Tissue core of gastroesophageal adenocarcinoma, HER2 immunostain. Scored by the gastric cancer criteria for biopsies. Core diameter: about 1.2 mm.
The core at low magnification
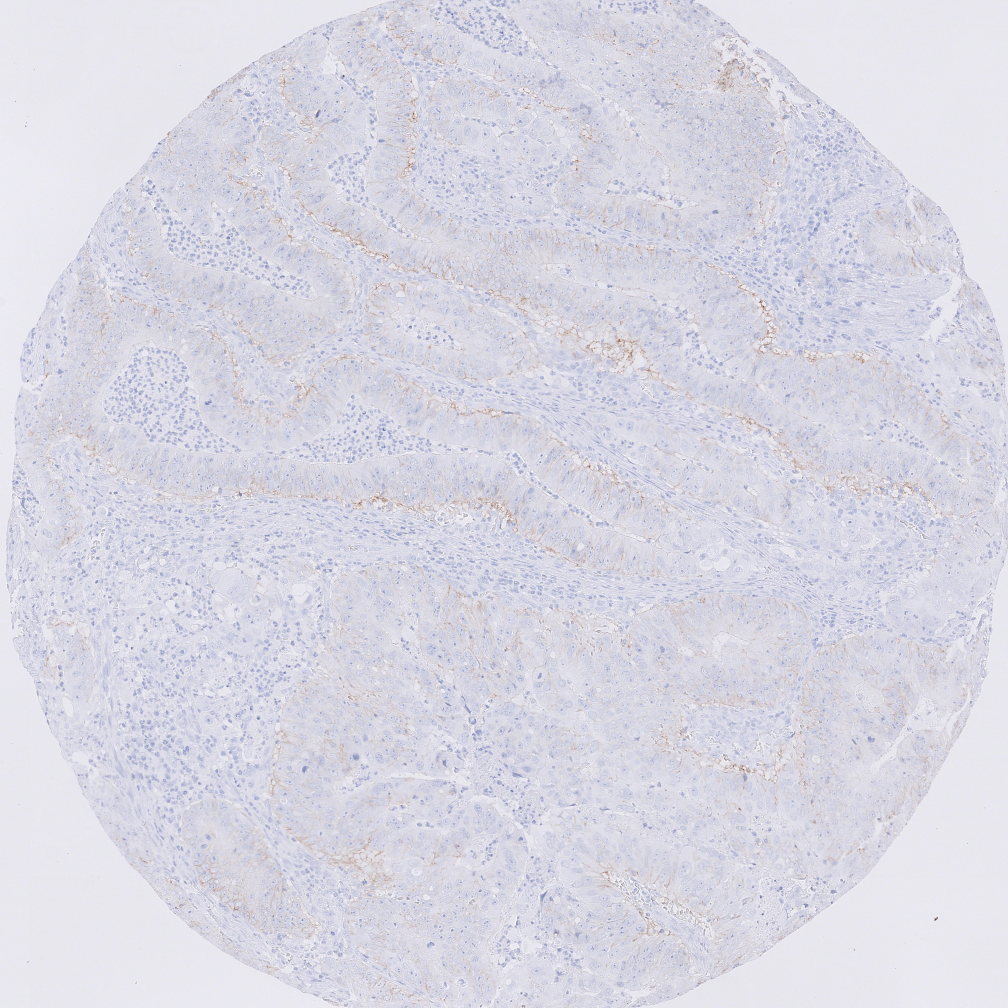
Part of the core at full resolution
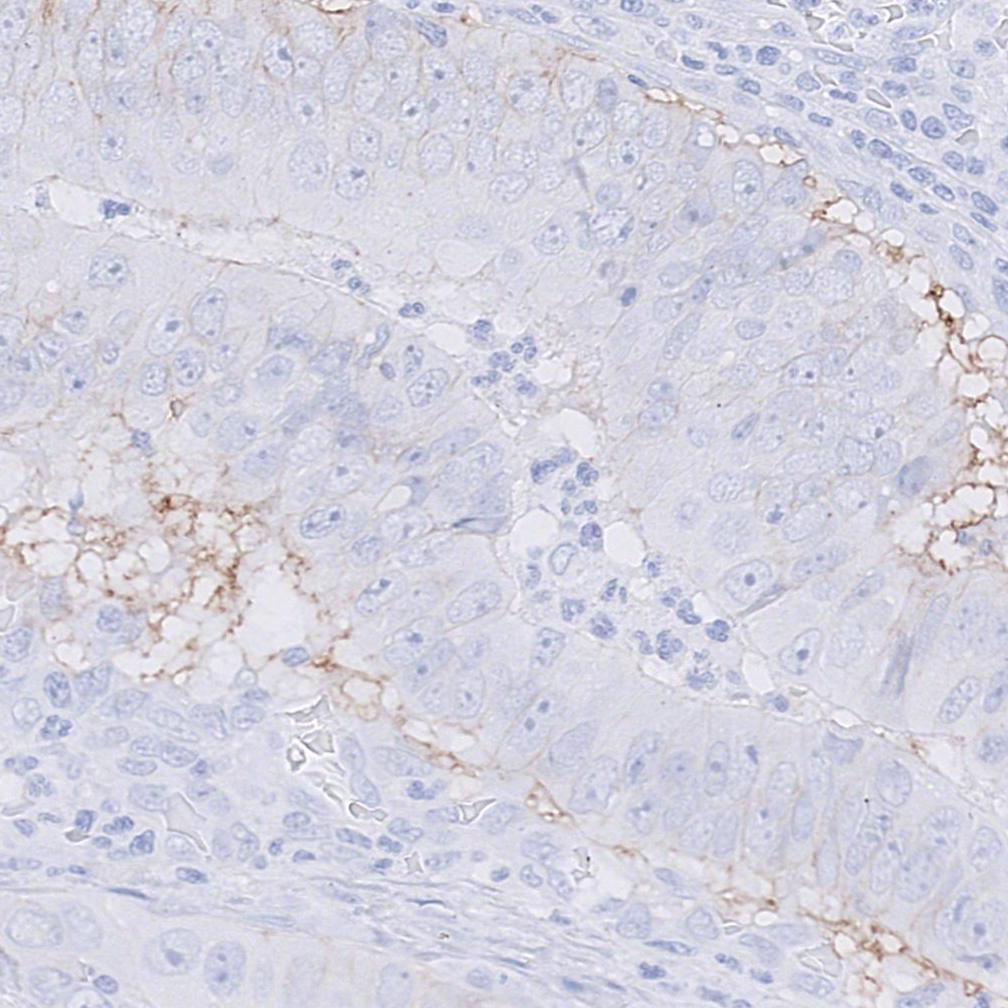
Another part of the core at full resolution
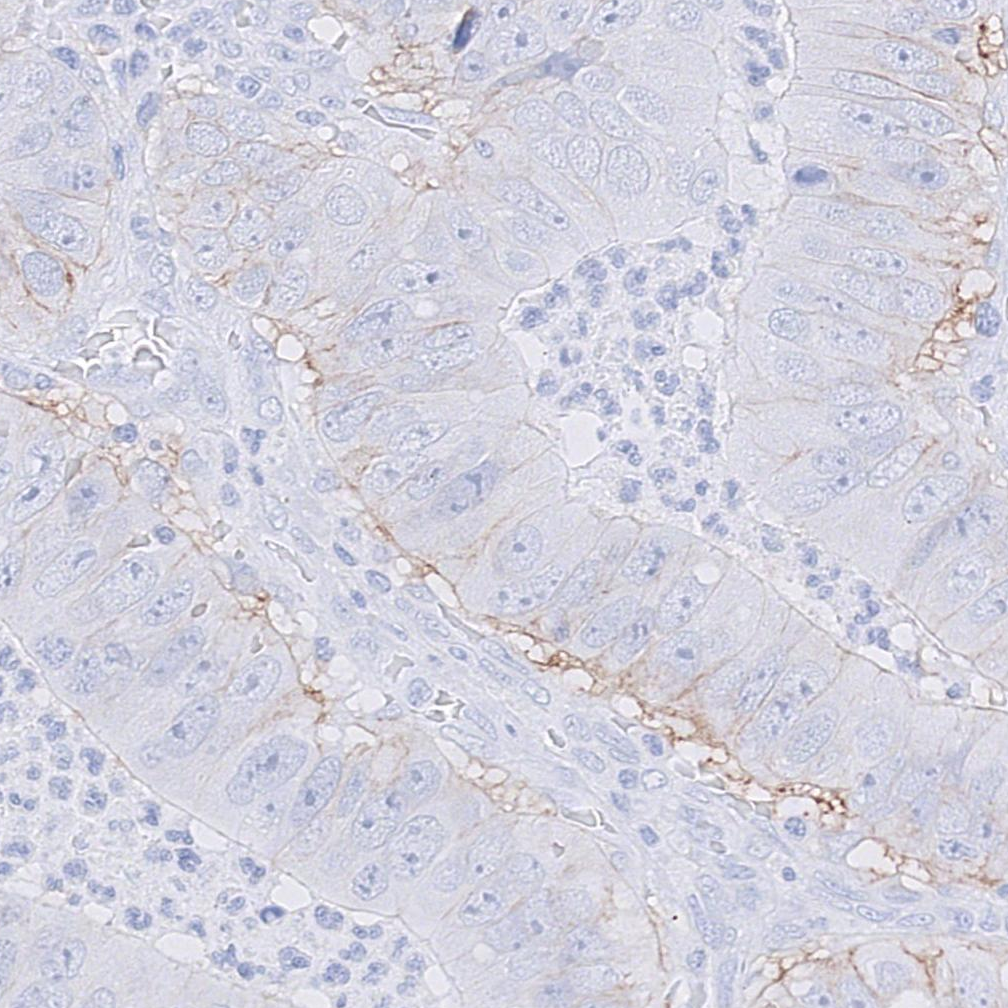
{"her2_score": "2+", "interpretation": "equivocal"}
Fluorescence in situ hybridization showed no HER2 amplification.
IHC 2+ with this result gives a final HER2 status of negative.